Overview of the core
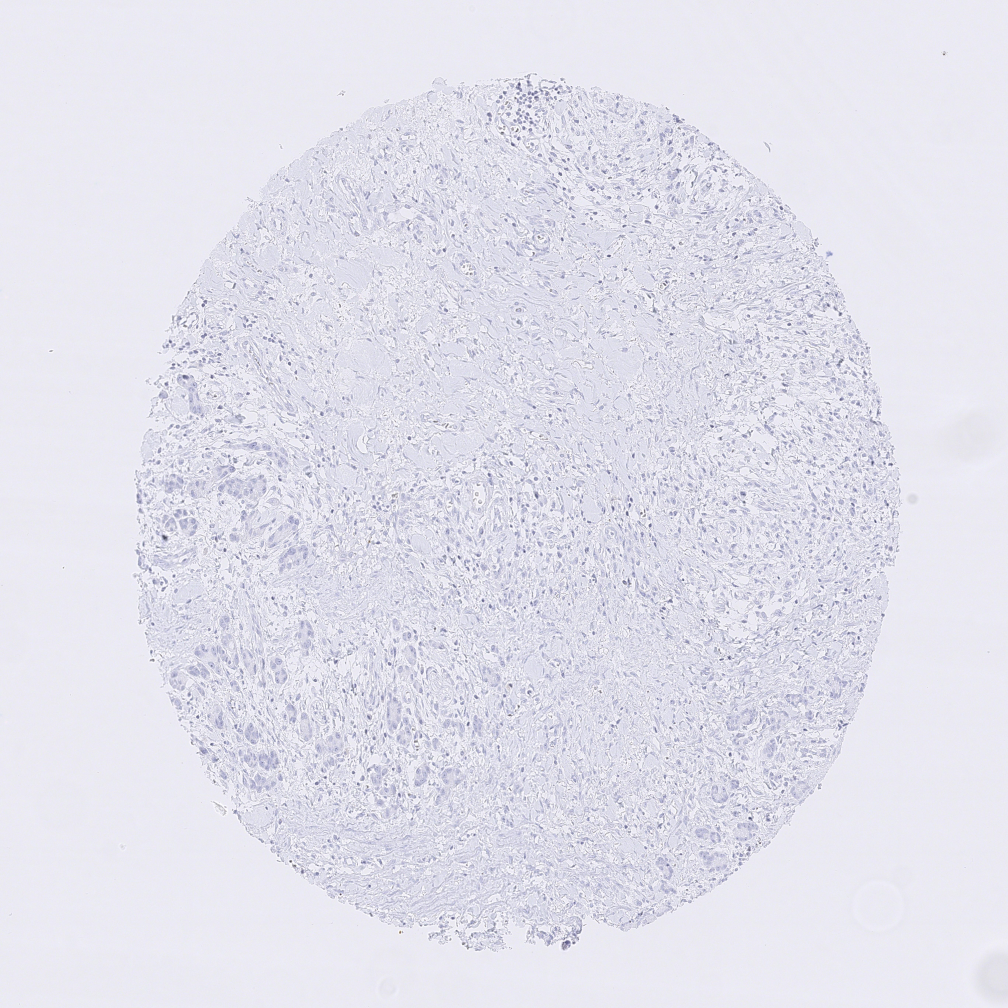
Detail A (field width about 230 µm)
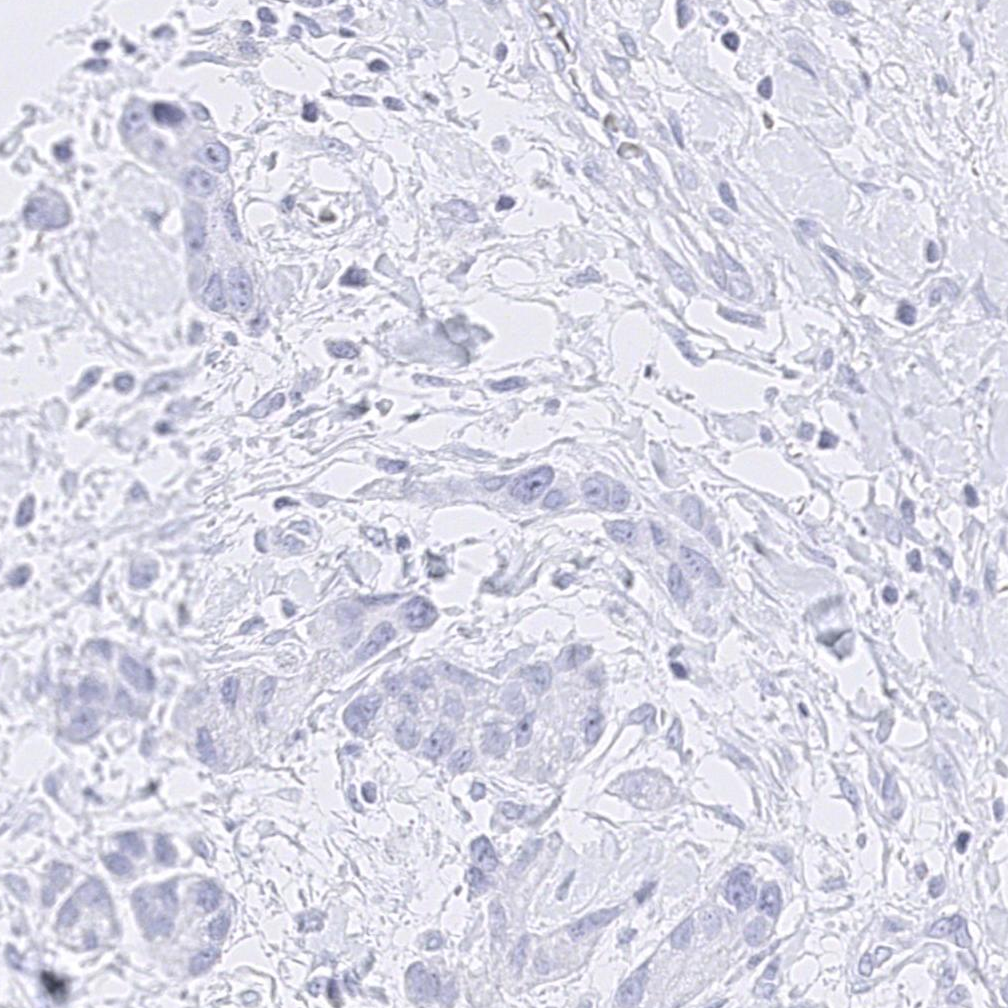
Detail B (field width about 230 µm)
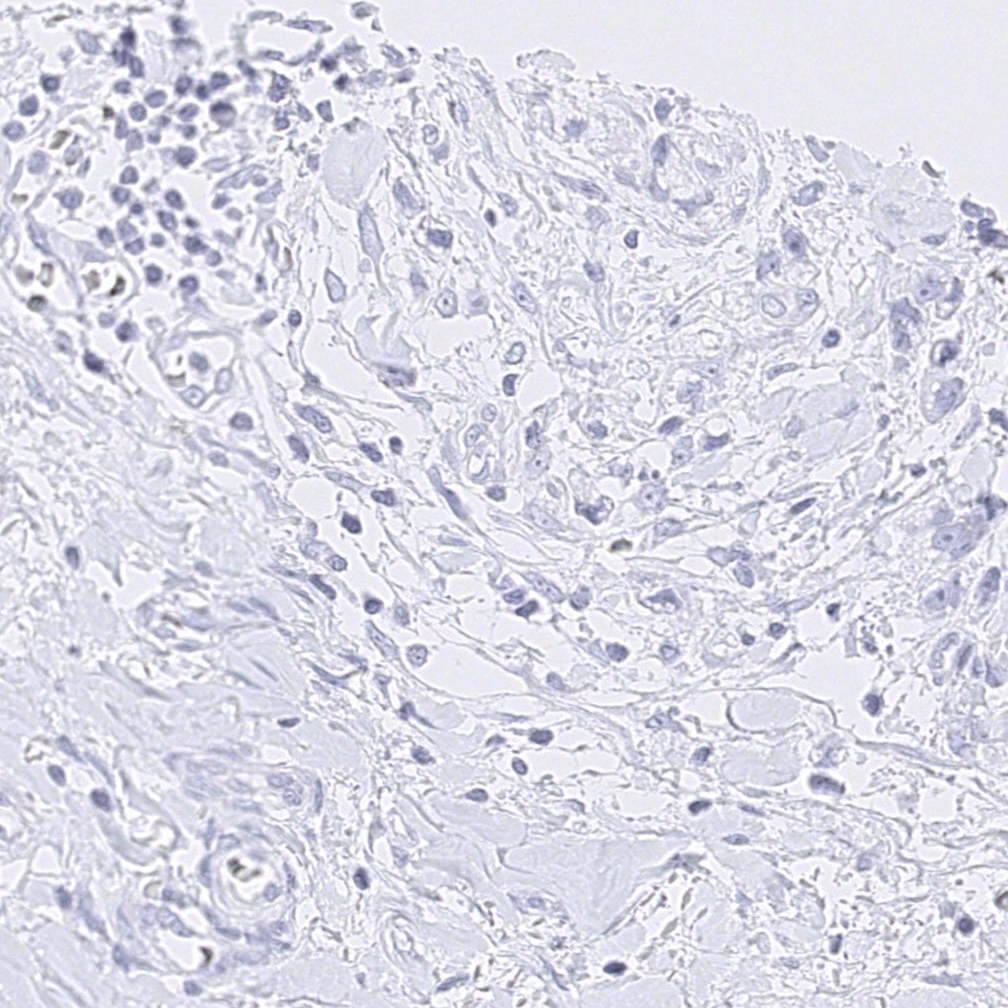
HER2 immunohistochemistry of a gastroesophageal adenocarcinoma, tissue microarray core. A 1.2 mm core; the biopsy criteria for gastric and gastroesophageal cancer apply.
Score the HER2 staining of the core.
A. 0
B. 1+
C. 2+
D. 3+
A. 0